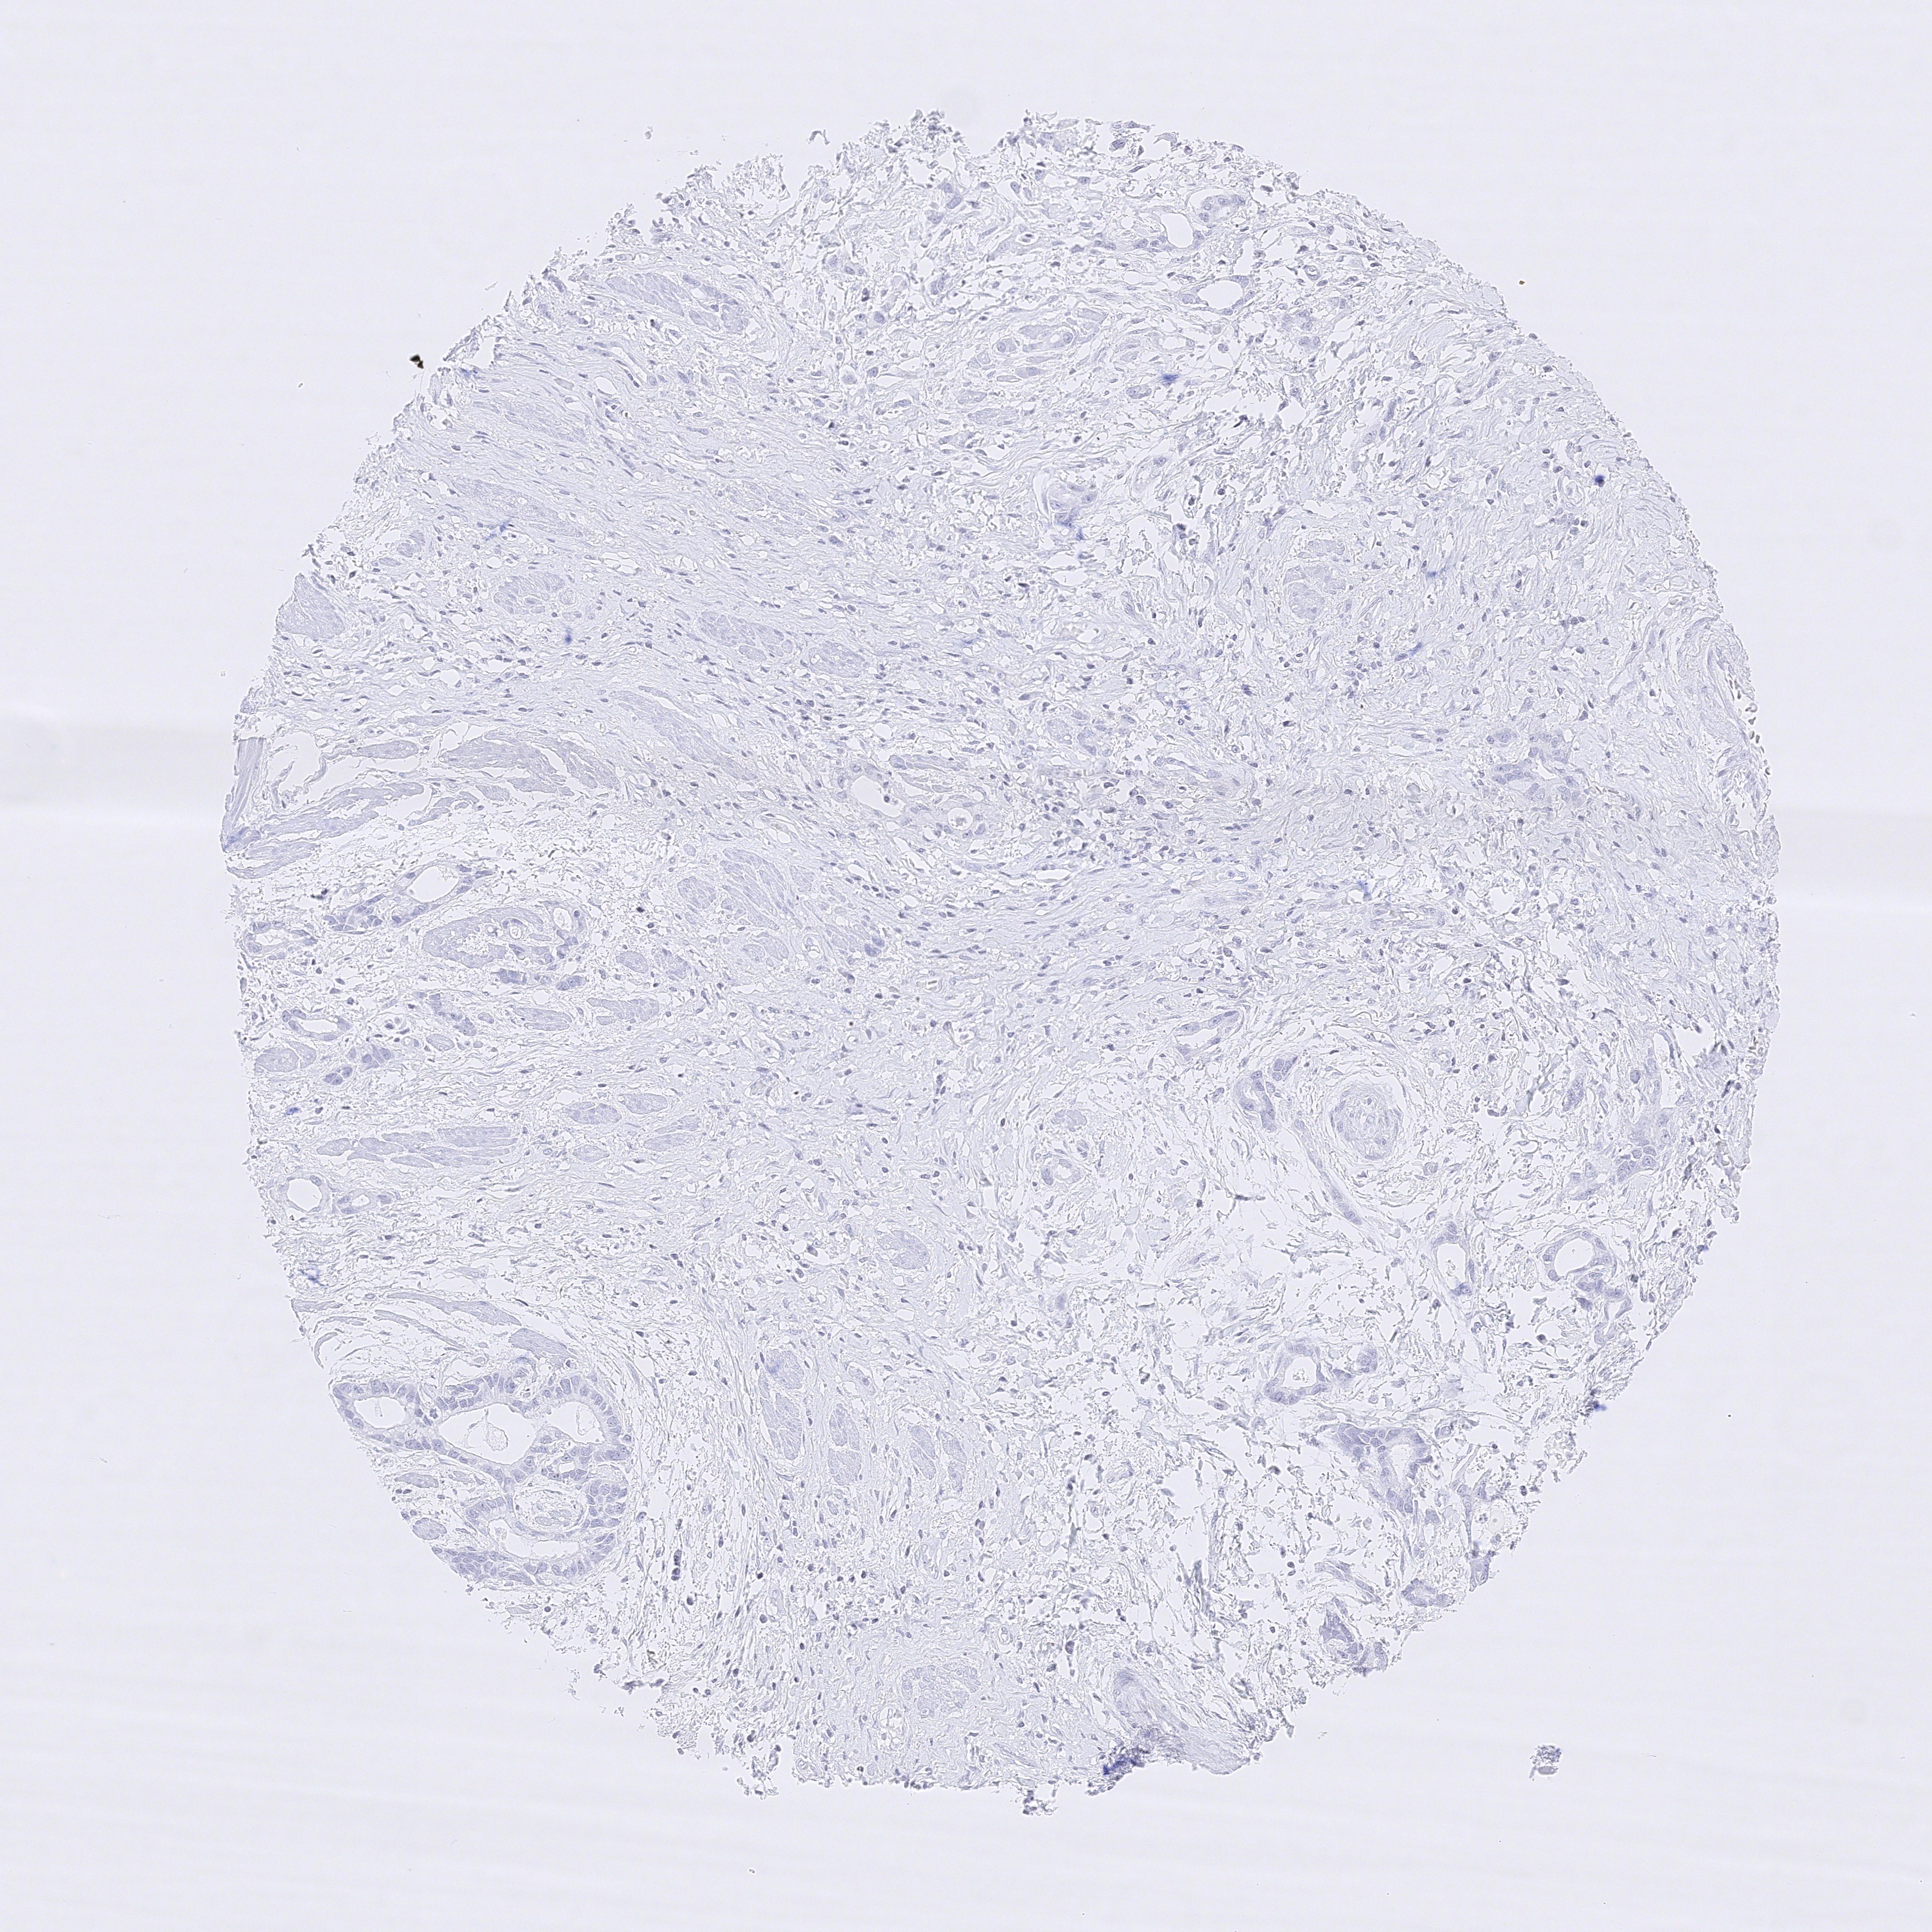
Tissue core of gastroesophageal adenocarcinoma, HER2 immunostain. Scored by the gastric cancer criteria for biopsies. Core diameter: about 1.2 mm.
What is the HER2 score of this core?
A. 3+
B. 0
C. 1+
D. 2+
B. 0